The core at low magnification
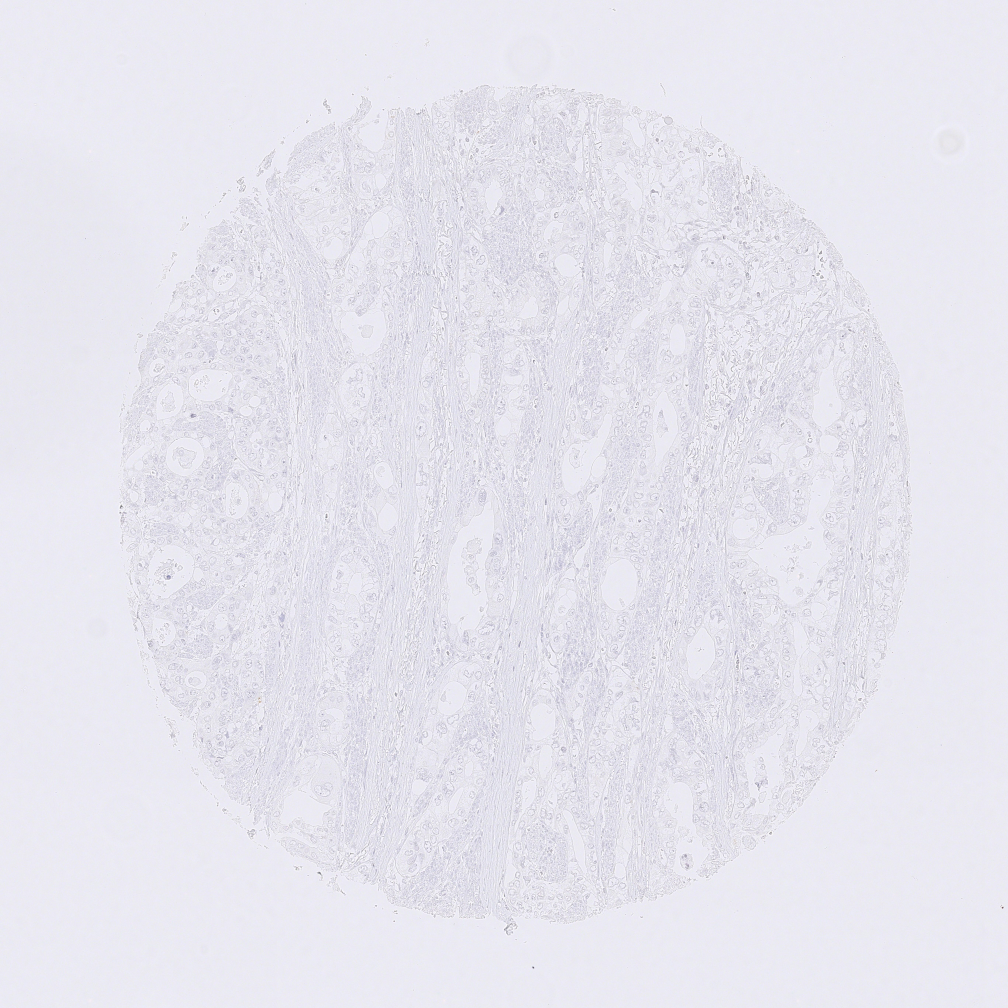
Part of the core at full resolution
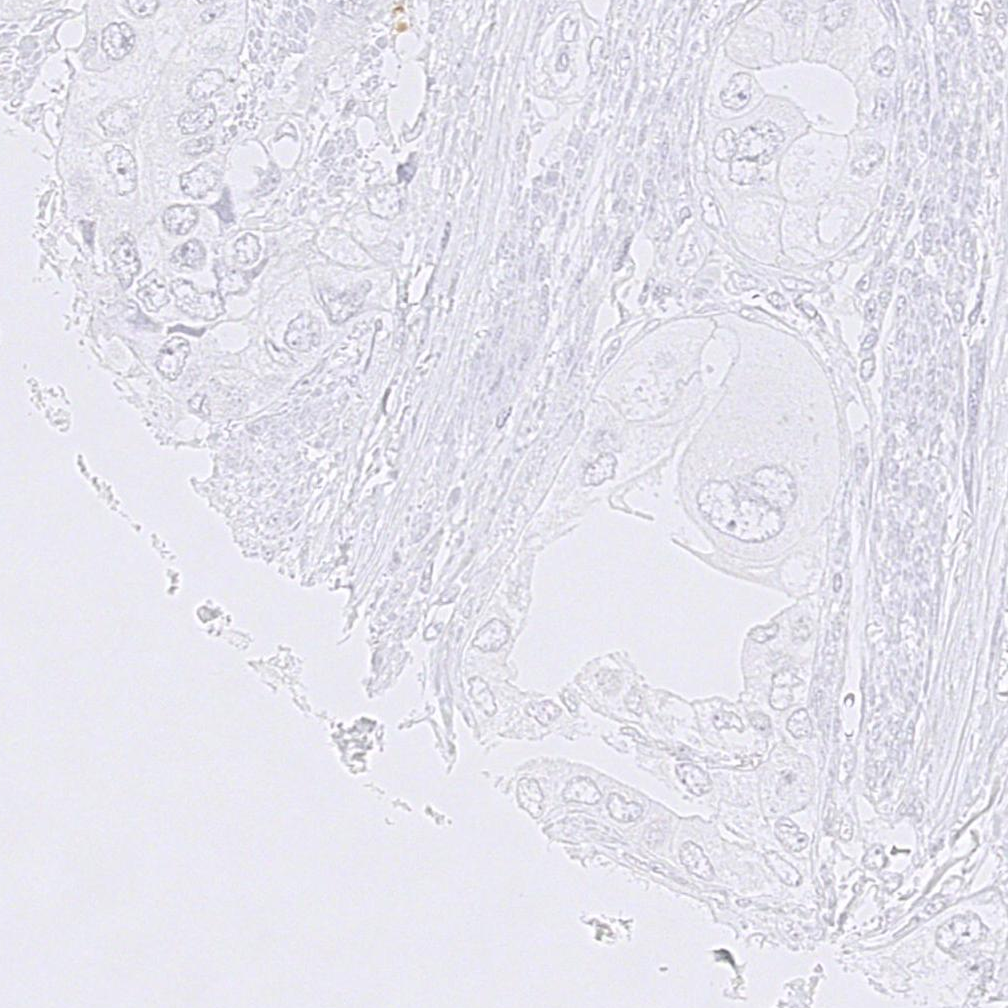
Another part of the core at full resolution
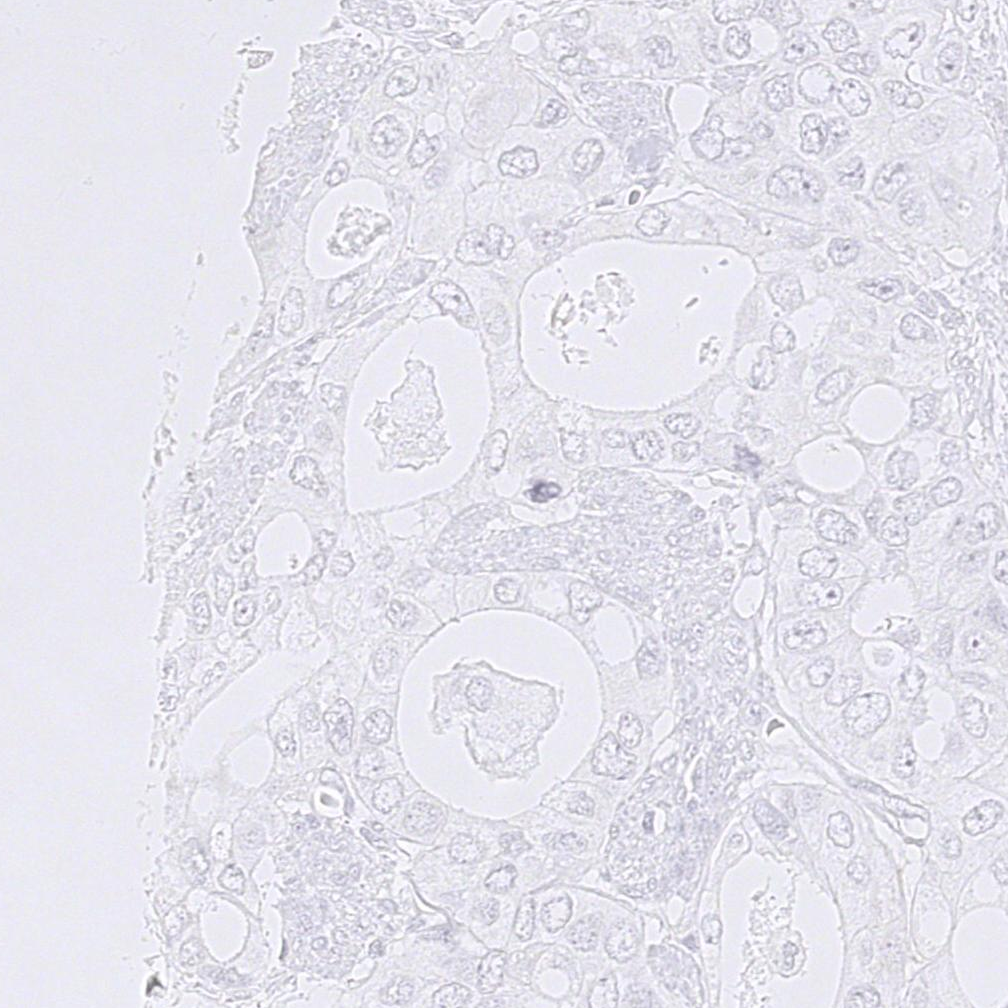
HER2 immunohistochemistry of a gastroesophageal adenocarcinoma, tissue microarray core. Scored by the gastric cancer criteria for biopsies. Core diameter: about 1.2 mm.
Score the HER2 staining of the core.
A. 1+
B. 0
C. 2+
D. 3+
B. 0